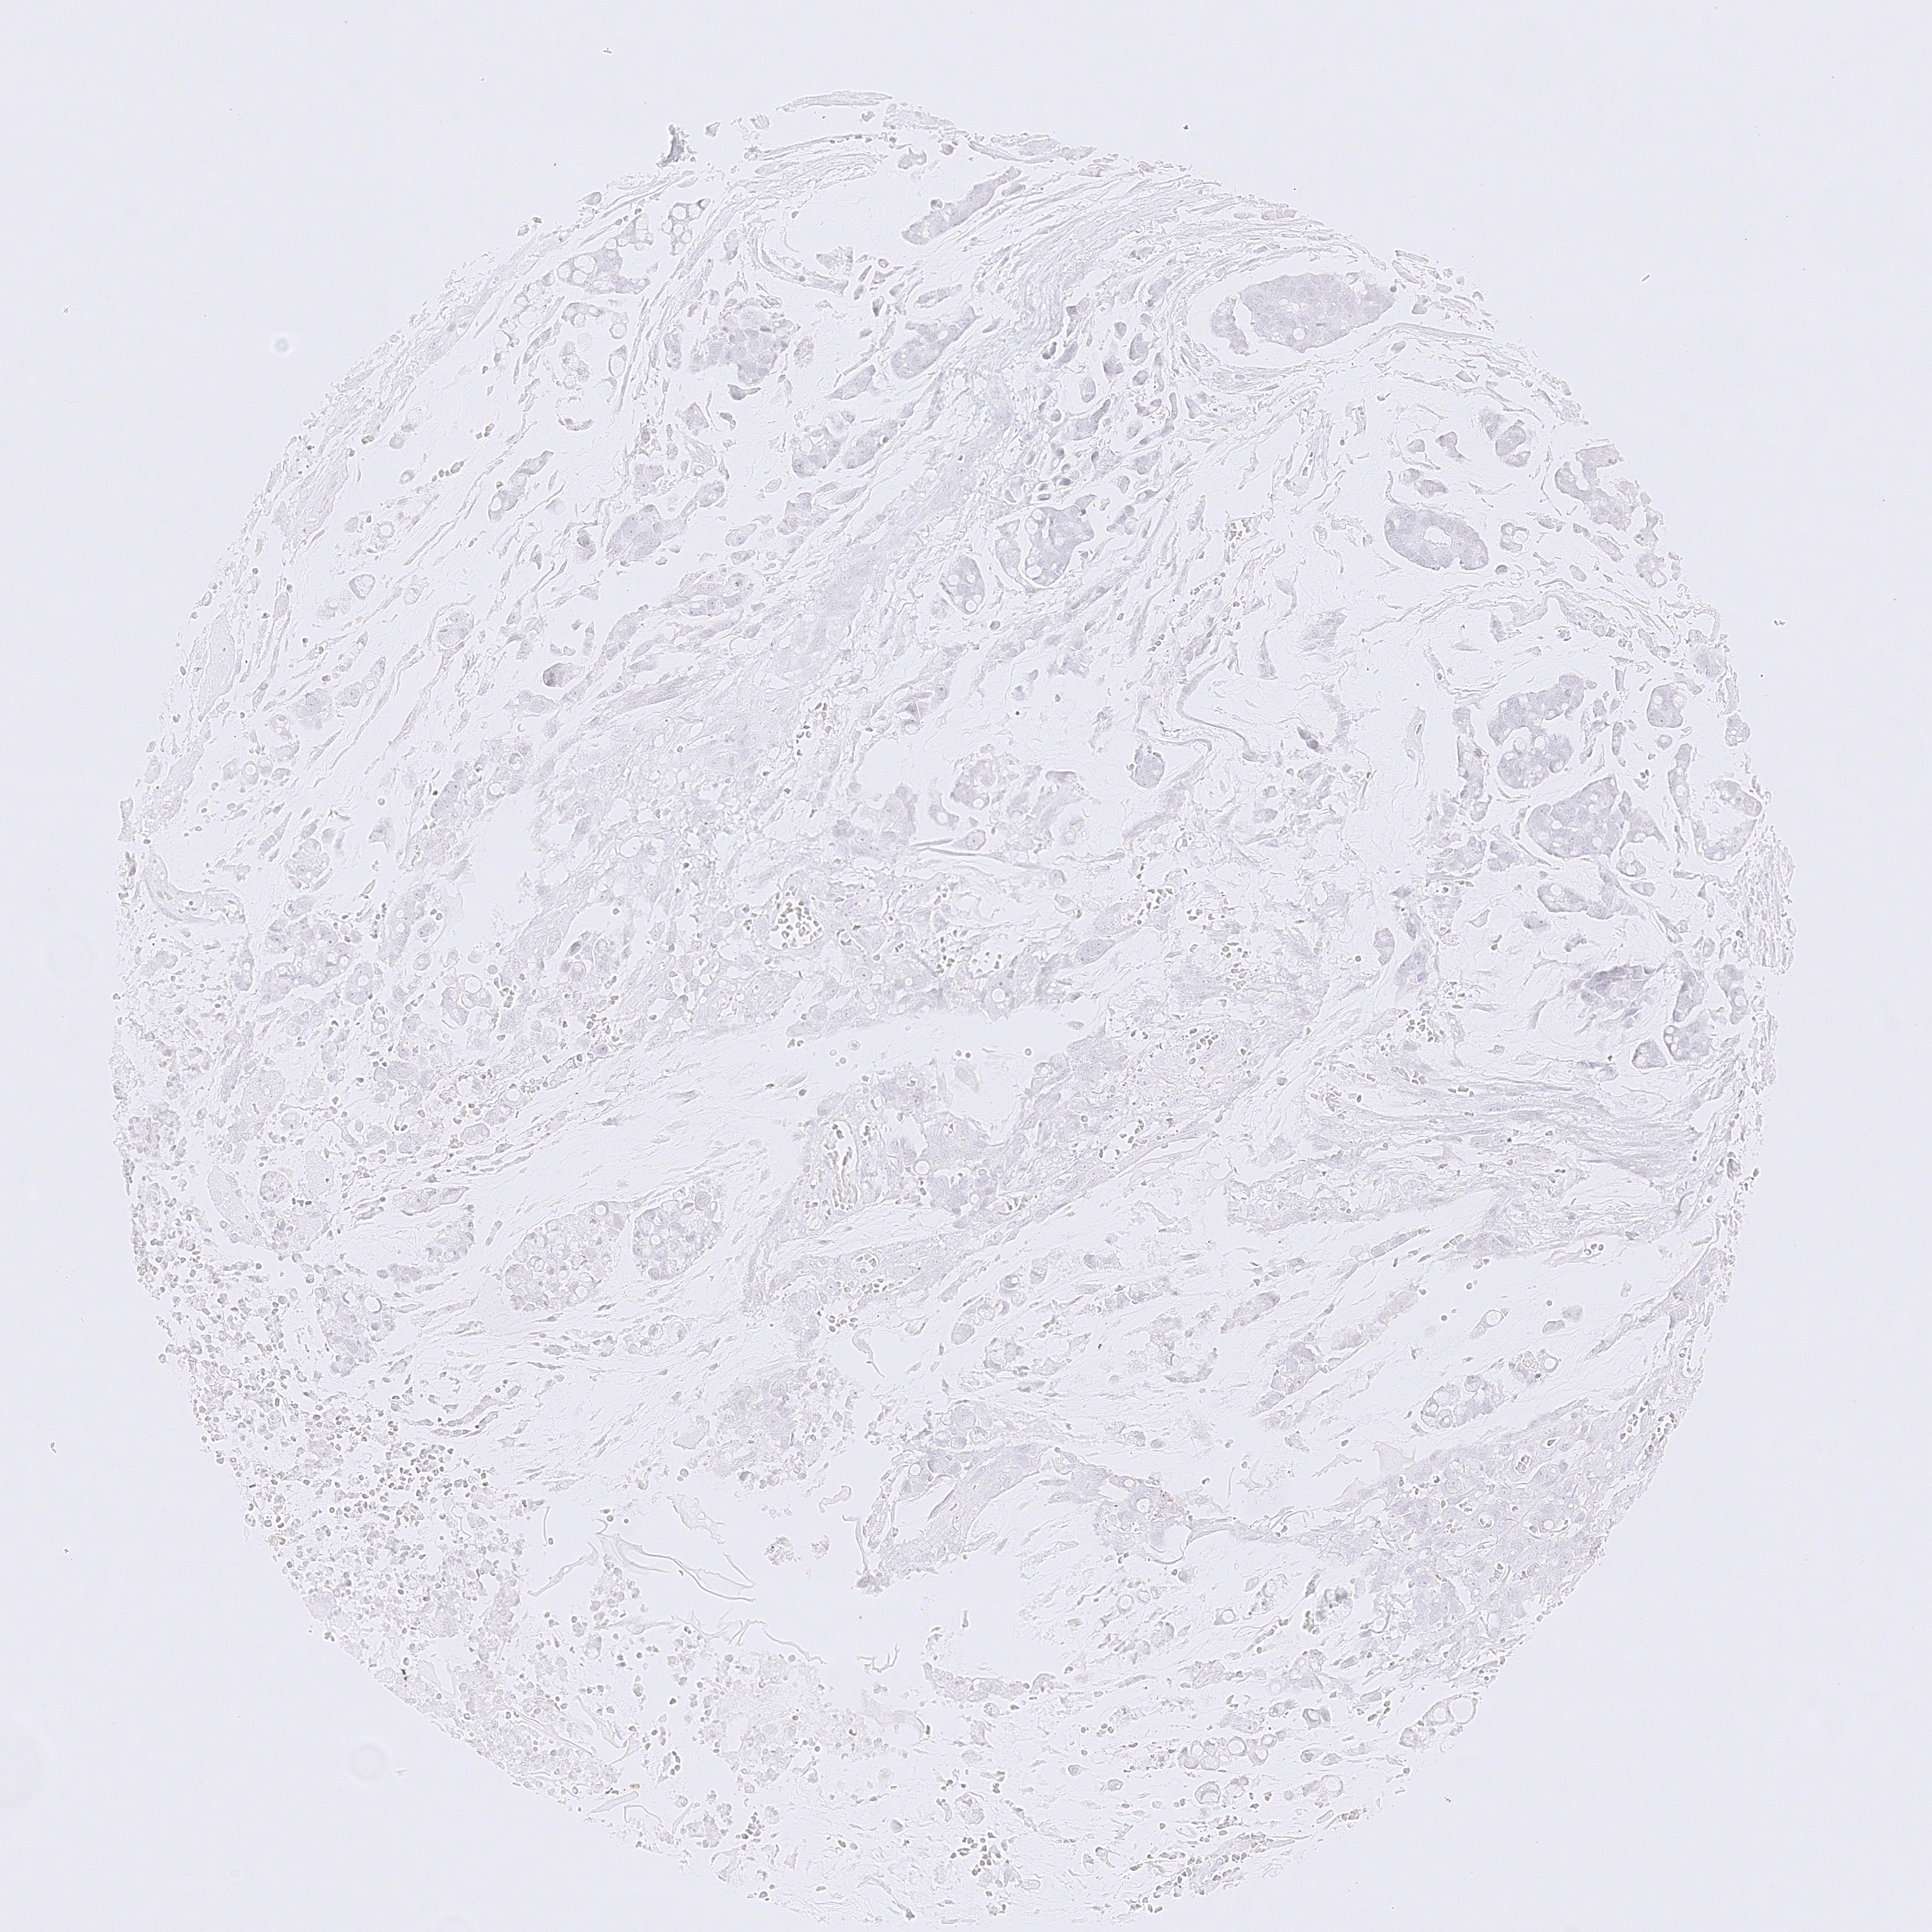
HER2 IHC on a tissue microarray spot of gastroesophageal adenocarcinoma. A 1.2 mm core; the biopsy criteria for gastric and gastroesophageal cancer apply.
IHC score 0, defined as no group of 5 or more tumor cells with membrane staining. The result is negative.